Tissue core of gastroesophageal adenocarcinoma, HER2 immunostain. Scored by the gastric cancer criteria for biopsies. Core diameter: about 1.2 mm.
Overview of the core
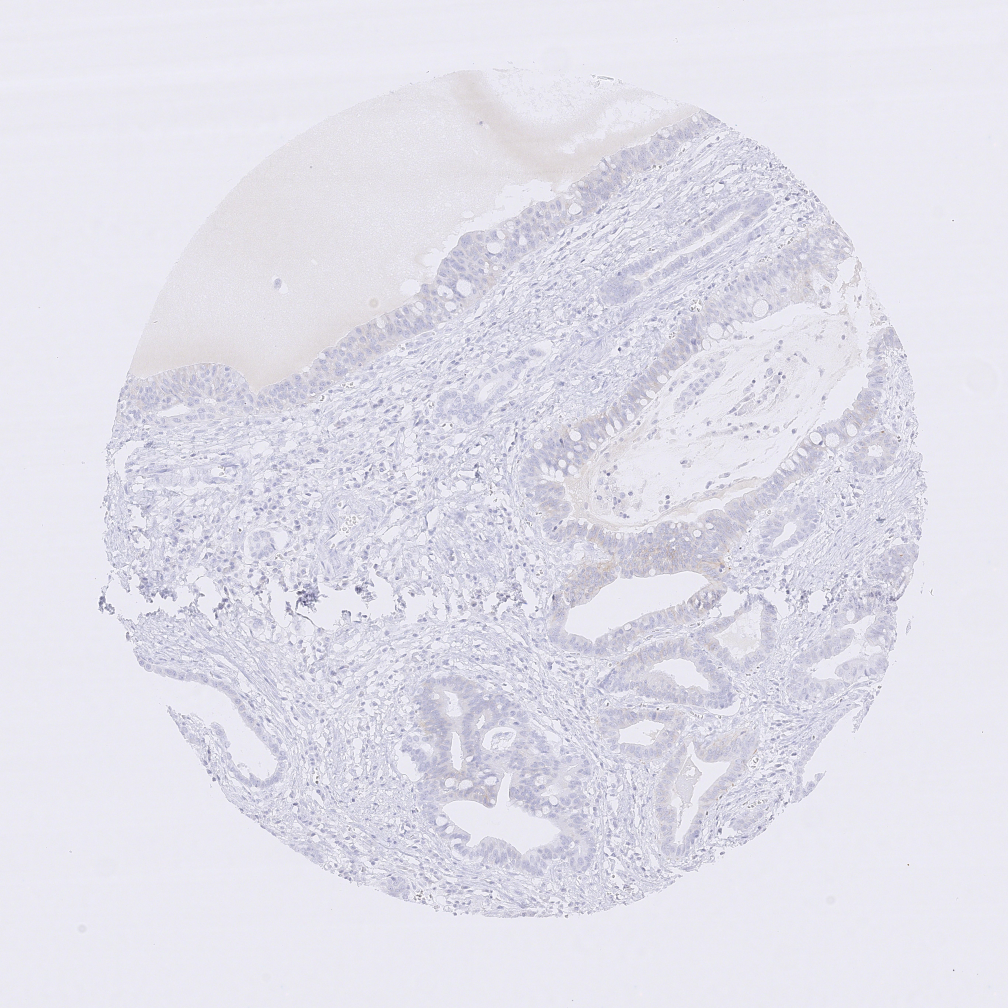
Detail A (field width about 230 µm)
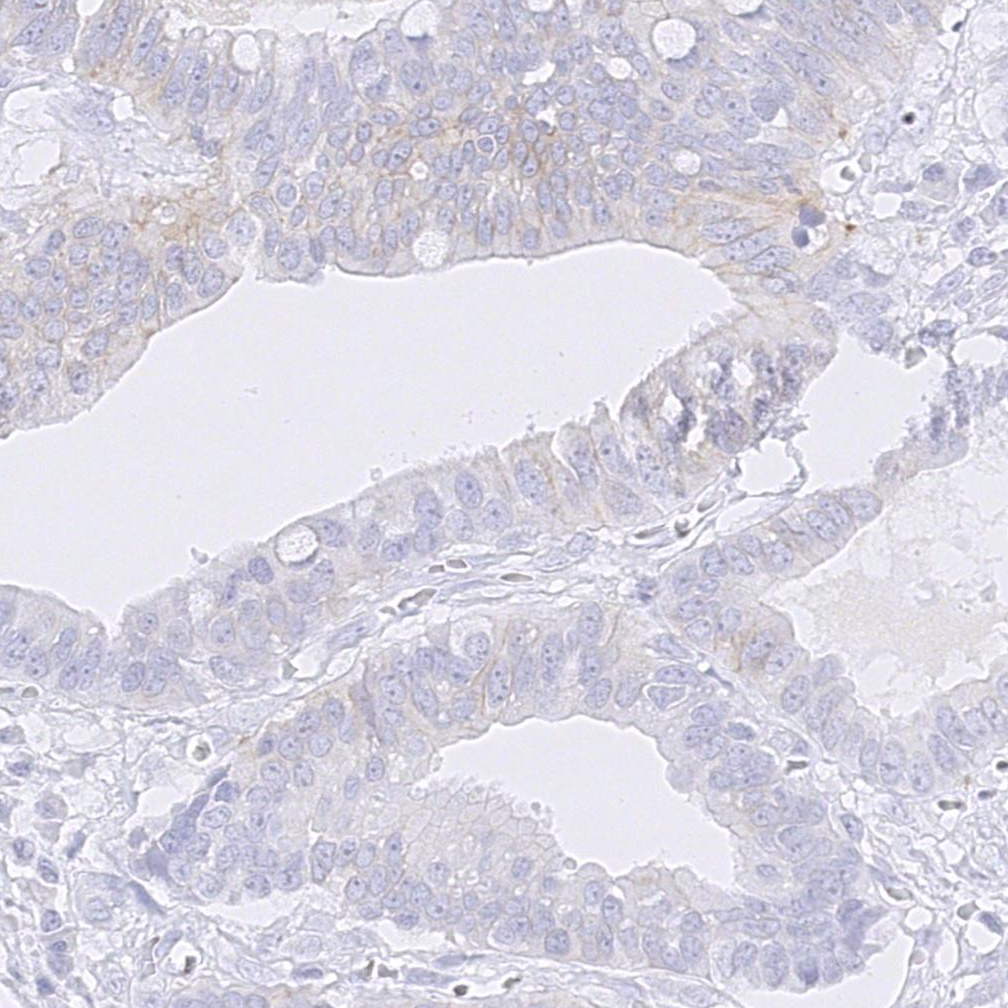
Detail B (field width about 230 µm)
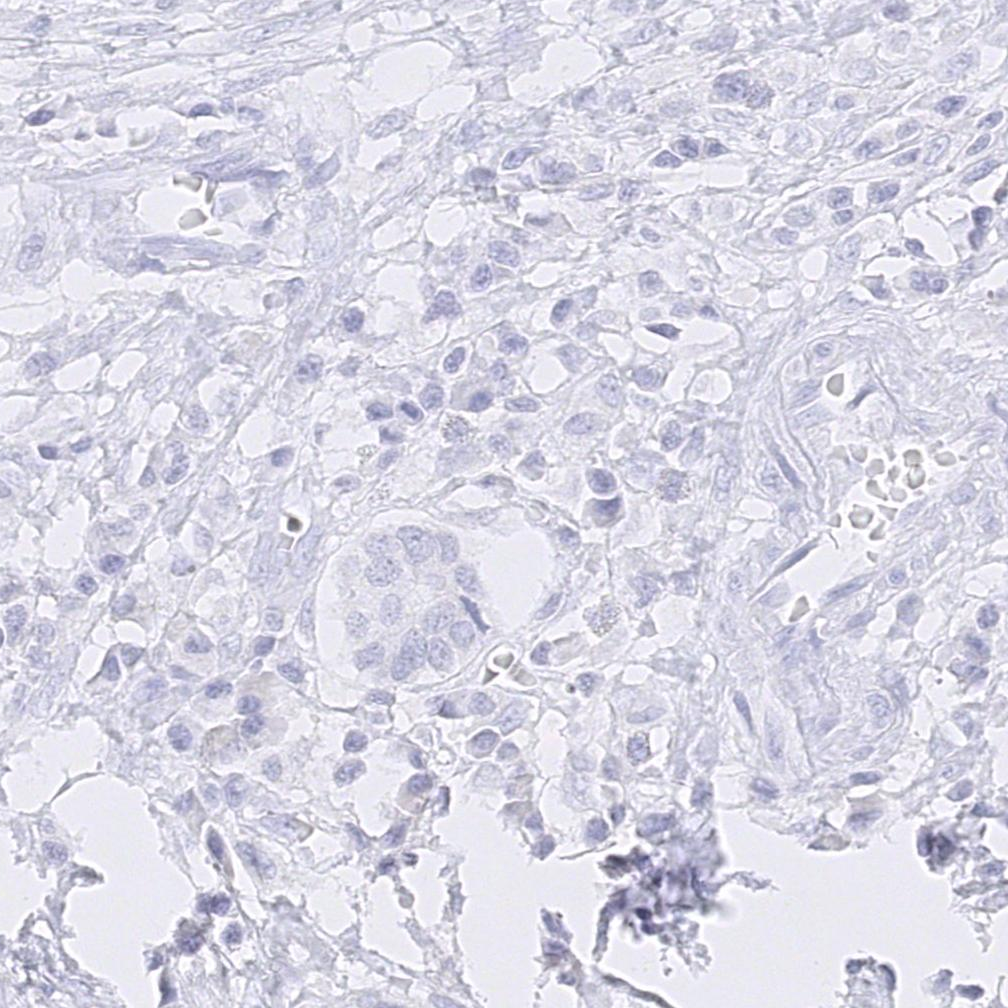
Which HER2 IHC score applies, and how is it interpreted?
HER2 IHC score 0, negative.